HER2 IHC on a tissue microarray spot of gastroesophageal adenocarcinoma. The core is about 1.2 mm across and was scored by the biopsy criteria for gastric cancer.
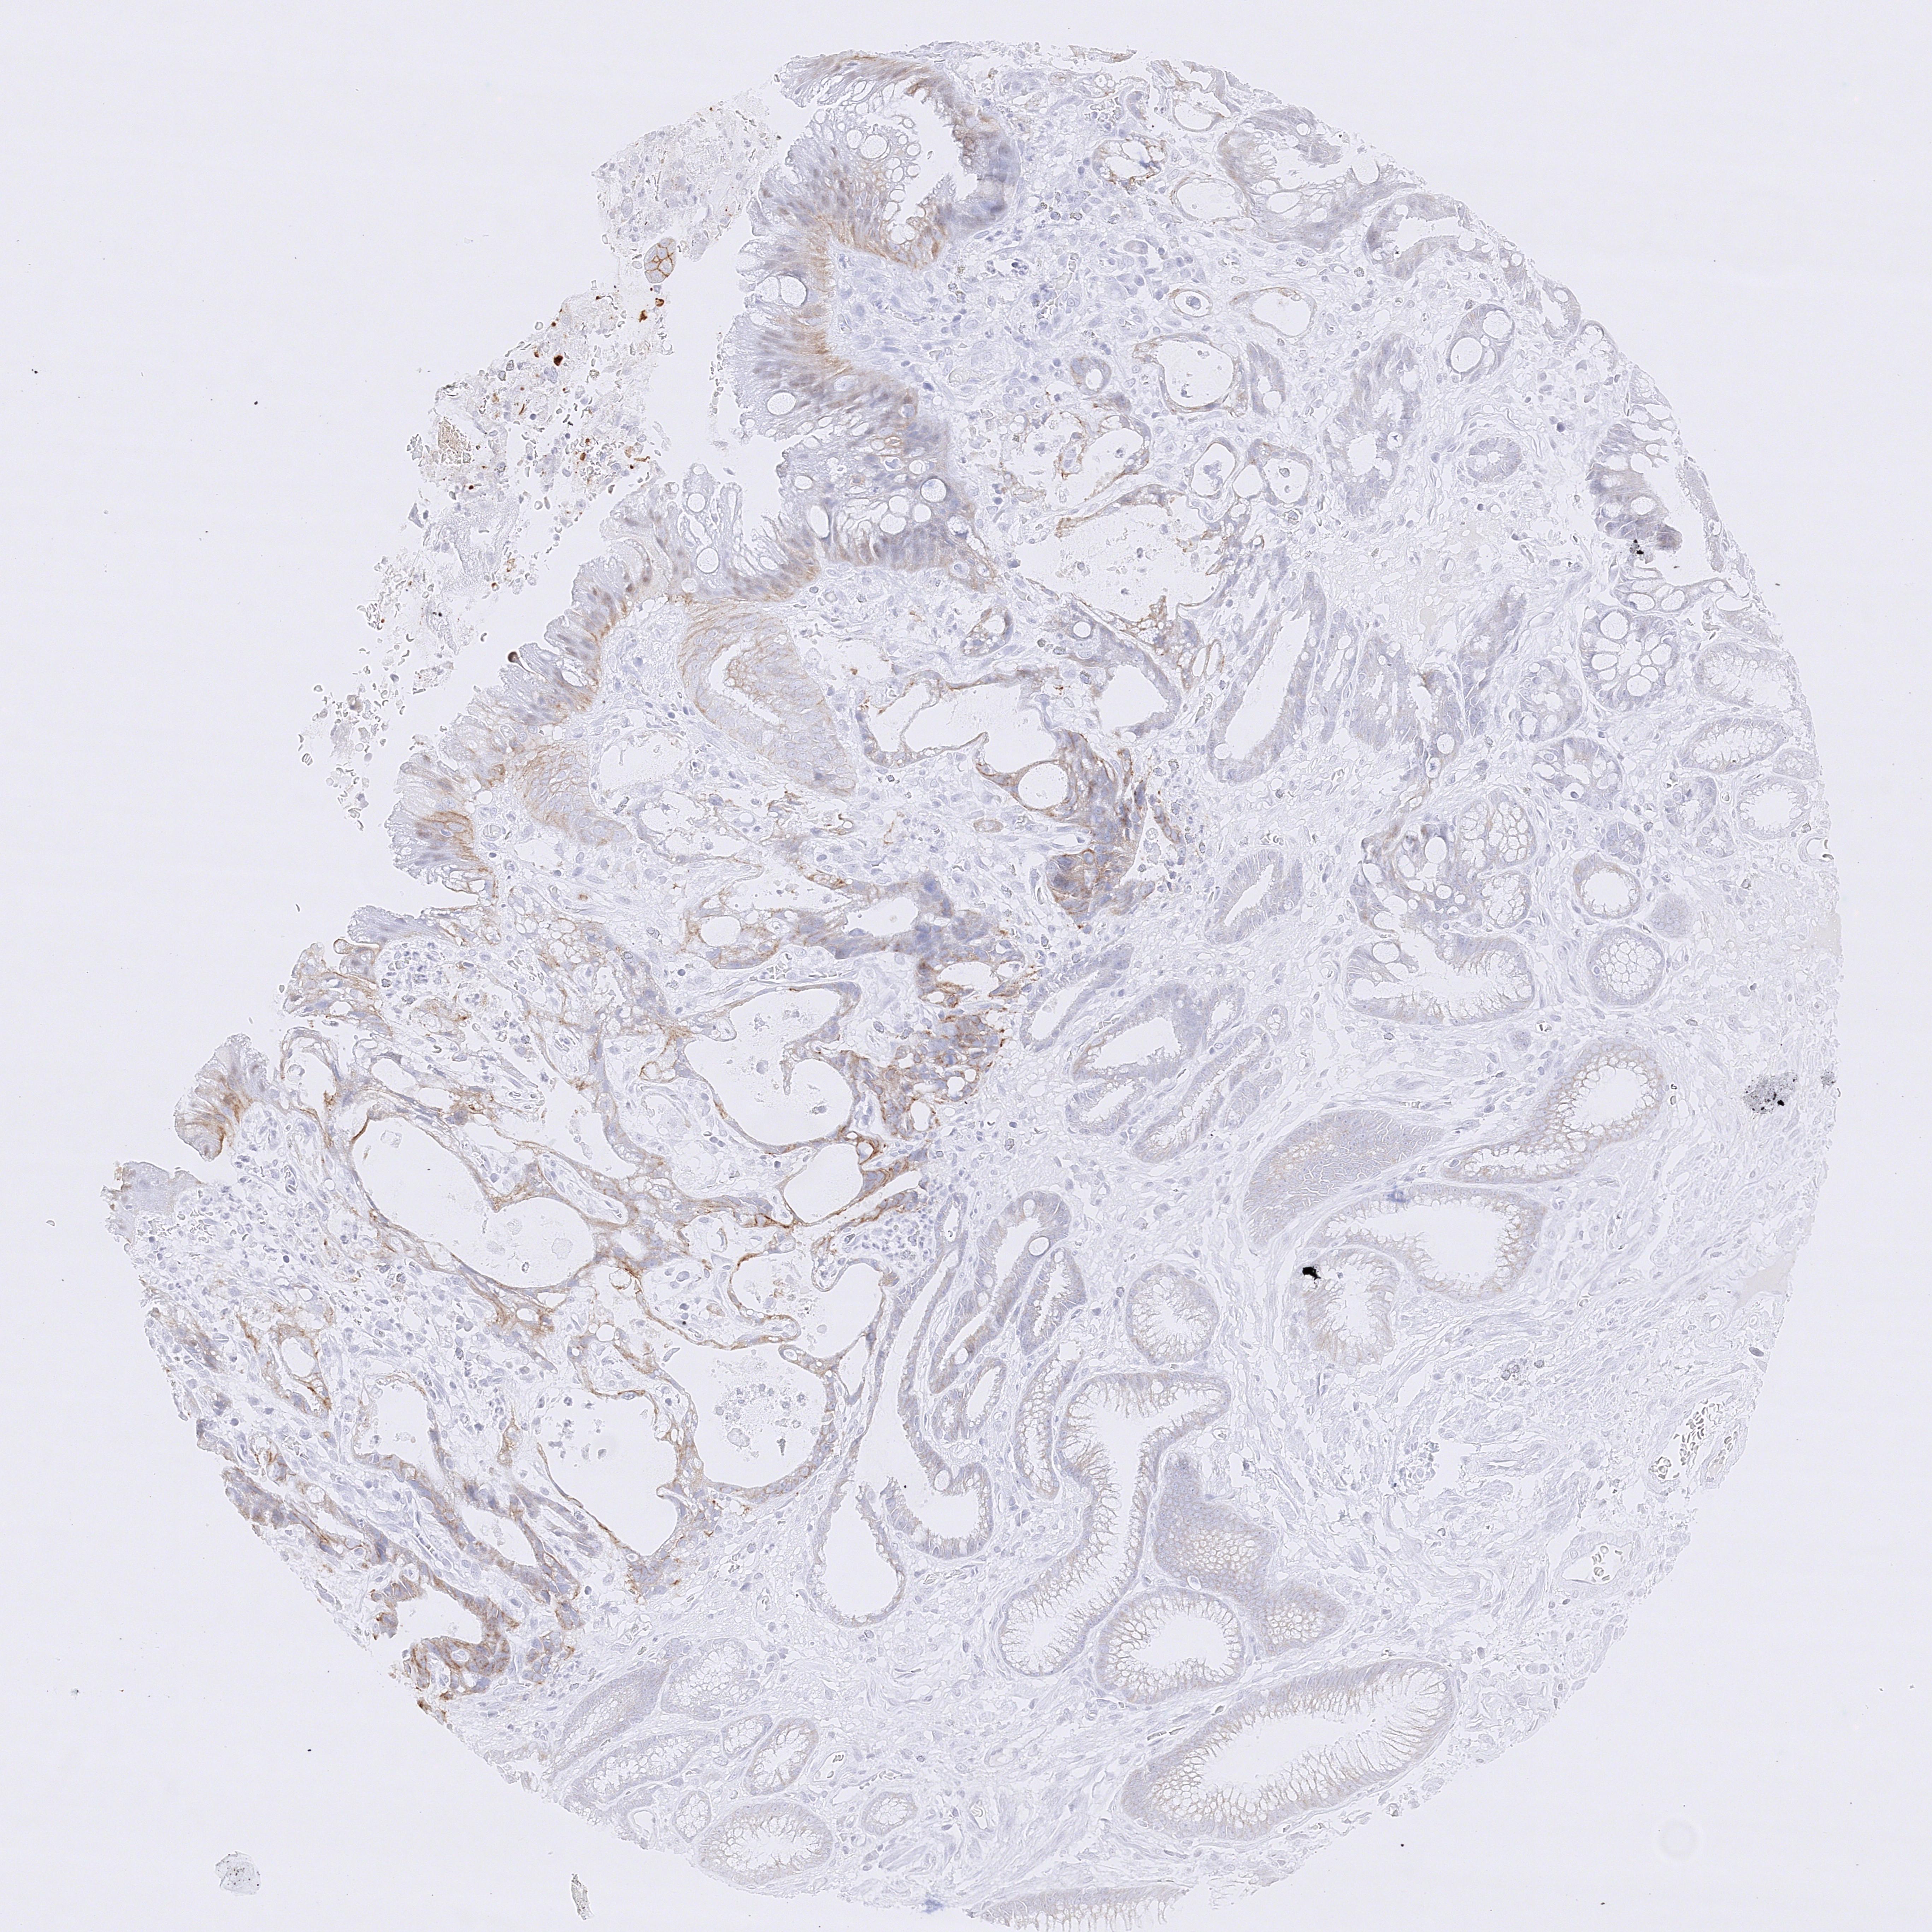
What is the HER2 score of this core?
Negative for HER2 by immunohistochemistry (score 1+).